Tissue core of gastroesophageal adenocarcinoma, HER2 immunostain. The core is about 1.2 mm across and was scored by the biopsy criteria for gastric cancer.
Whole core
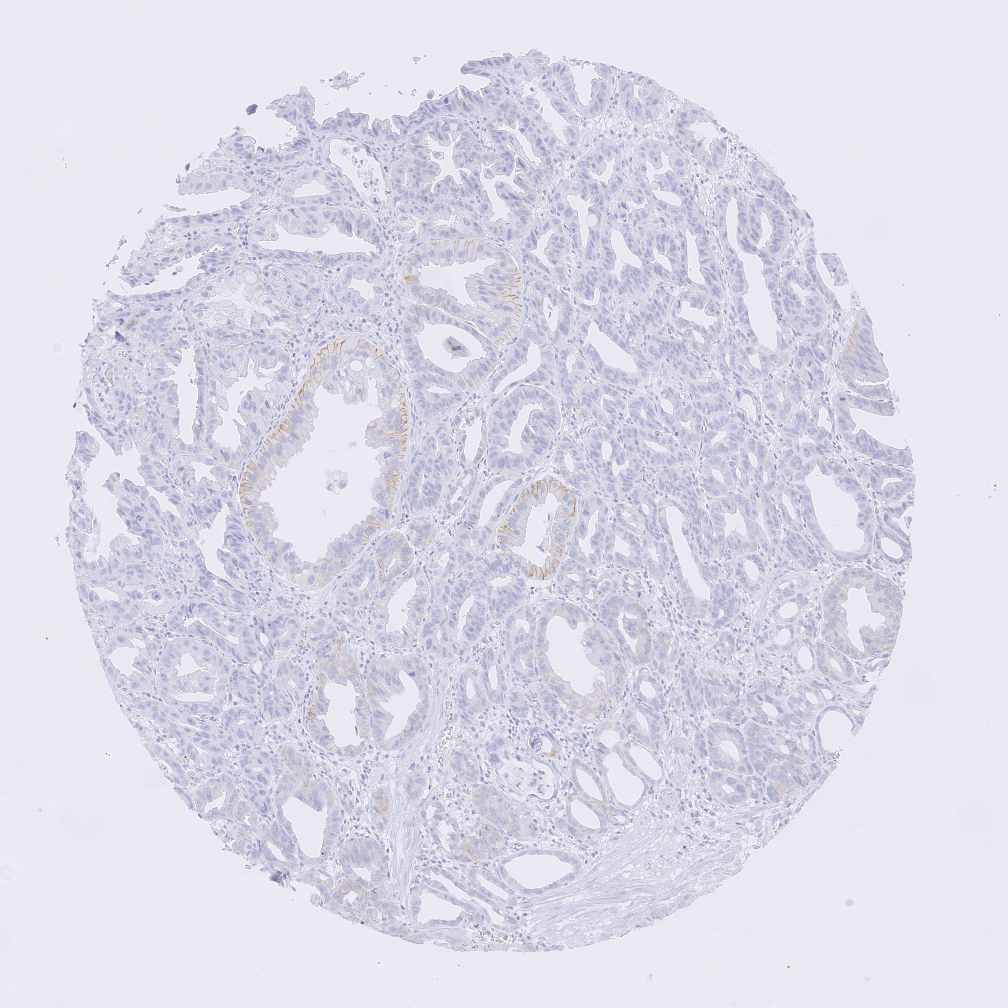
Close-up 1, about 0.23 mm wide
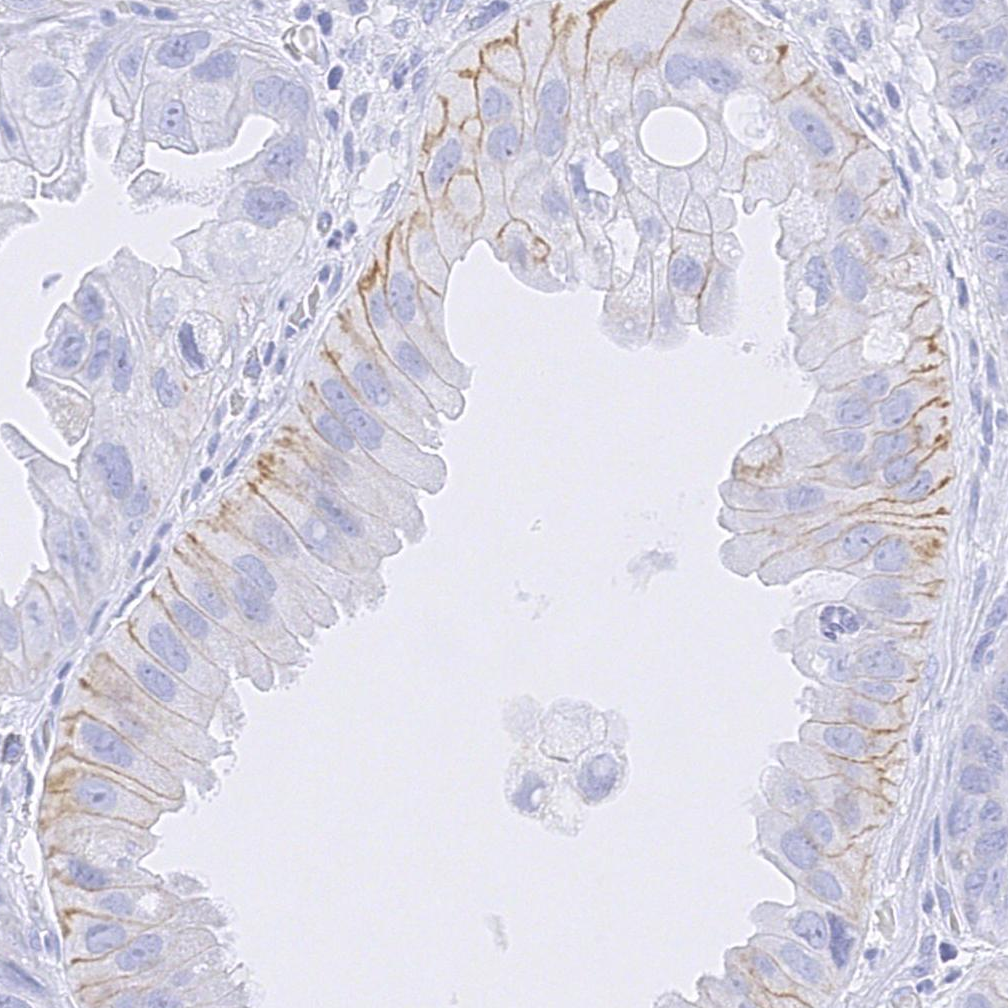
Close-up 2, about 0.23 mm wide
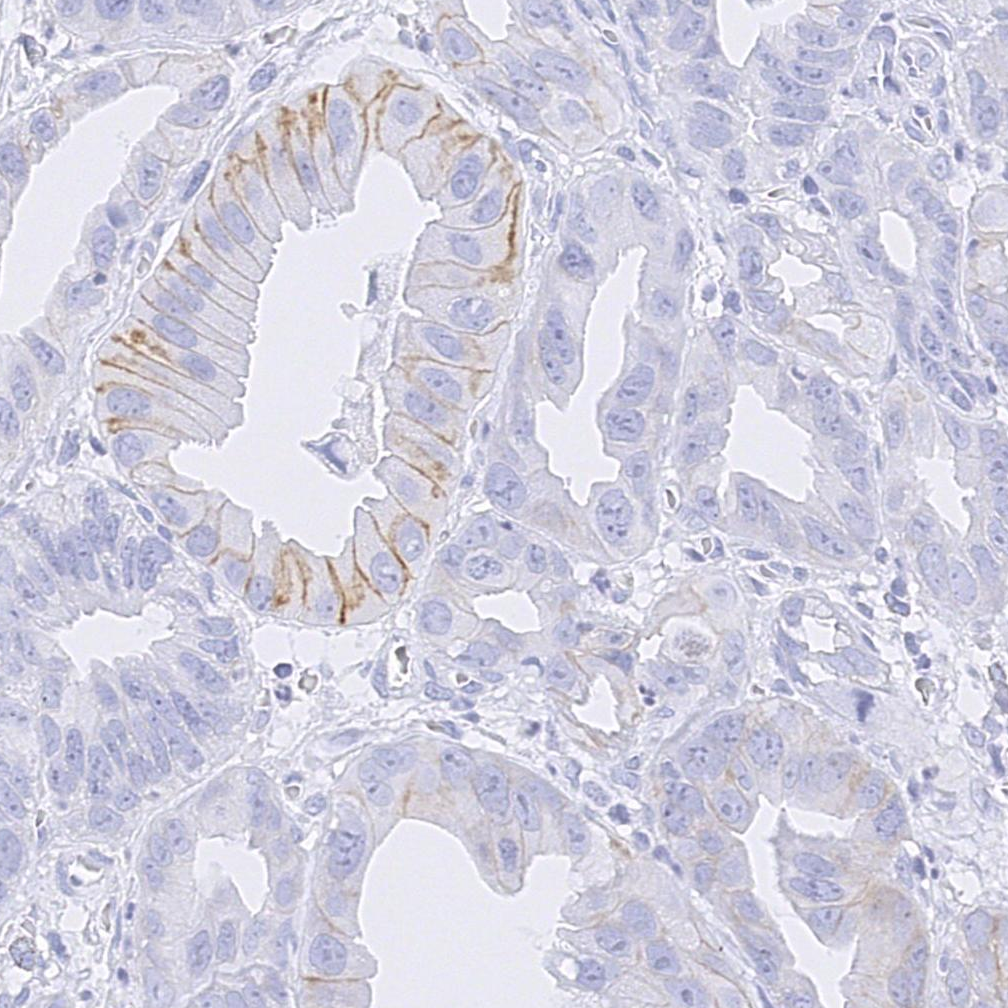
HER2 score: 1+
Interpretation: negative